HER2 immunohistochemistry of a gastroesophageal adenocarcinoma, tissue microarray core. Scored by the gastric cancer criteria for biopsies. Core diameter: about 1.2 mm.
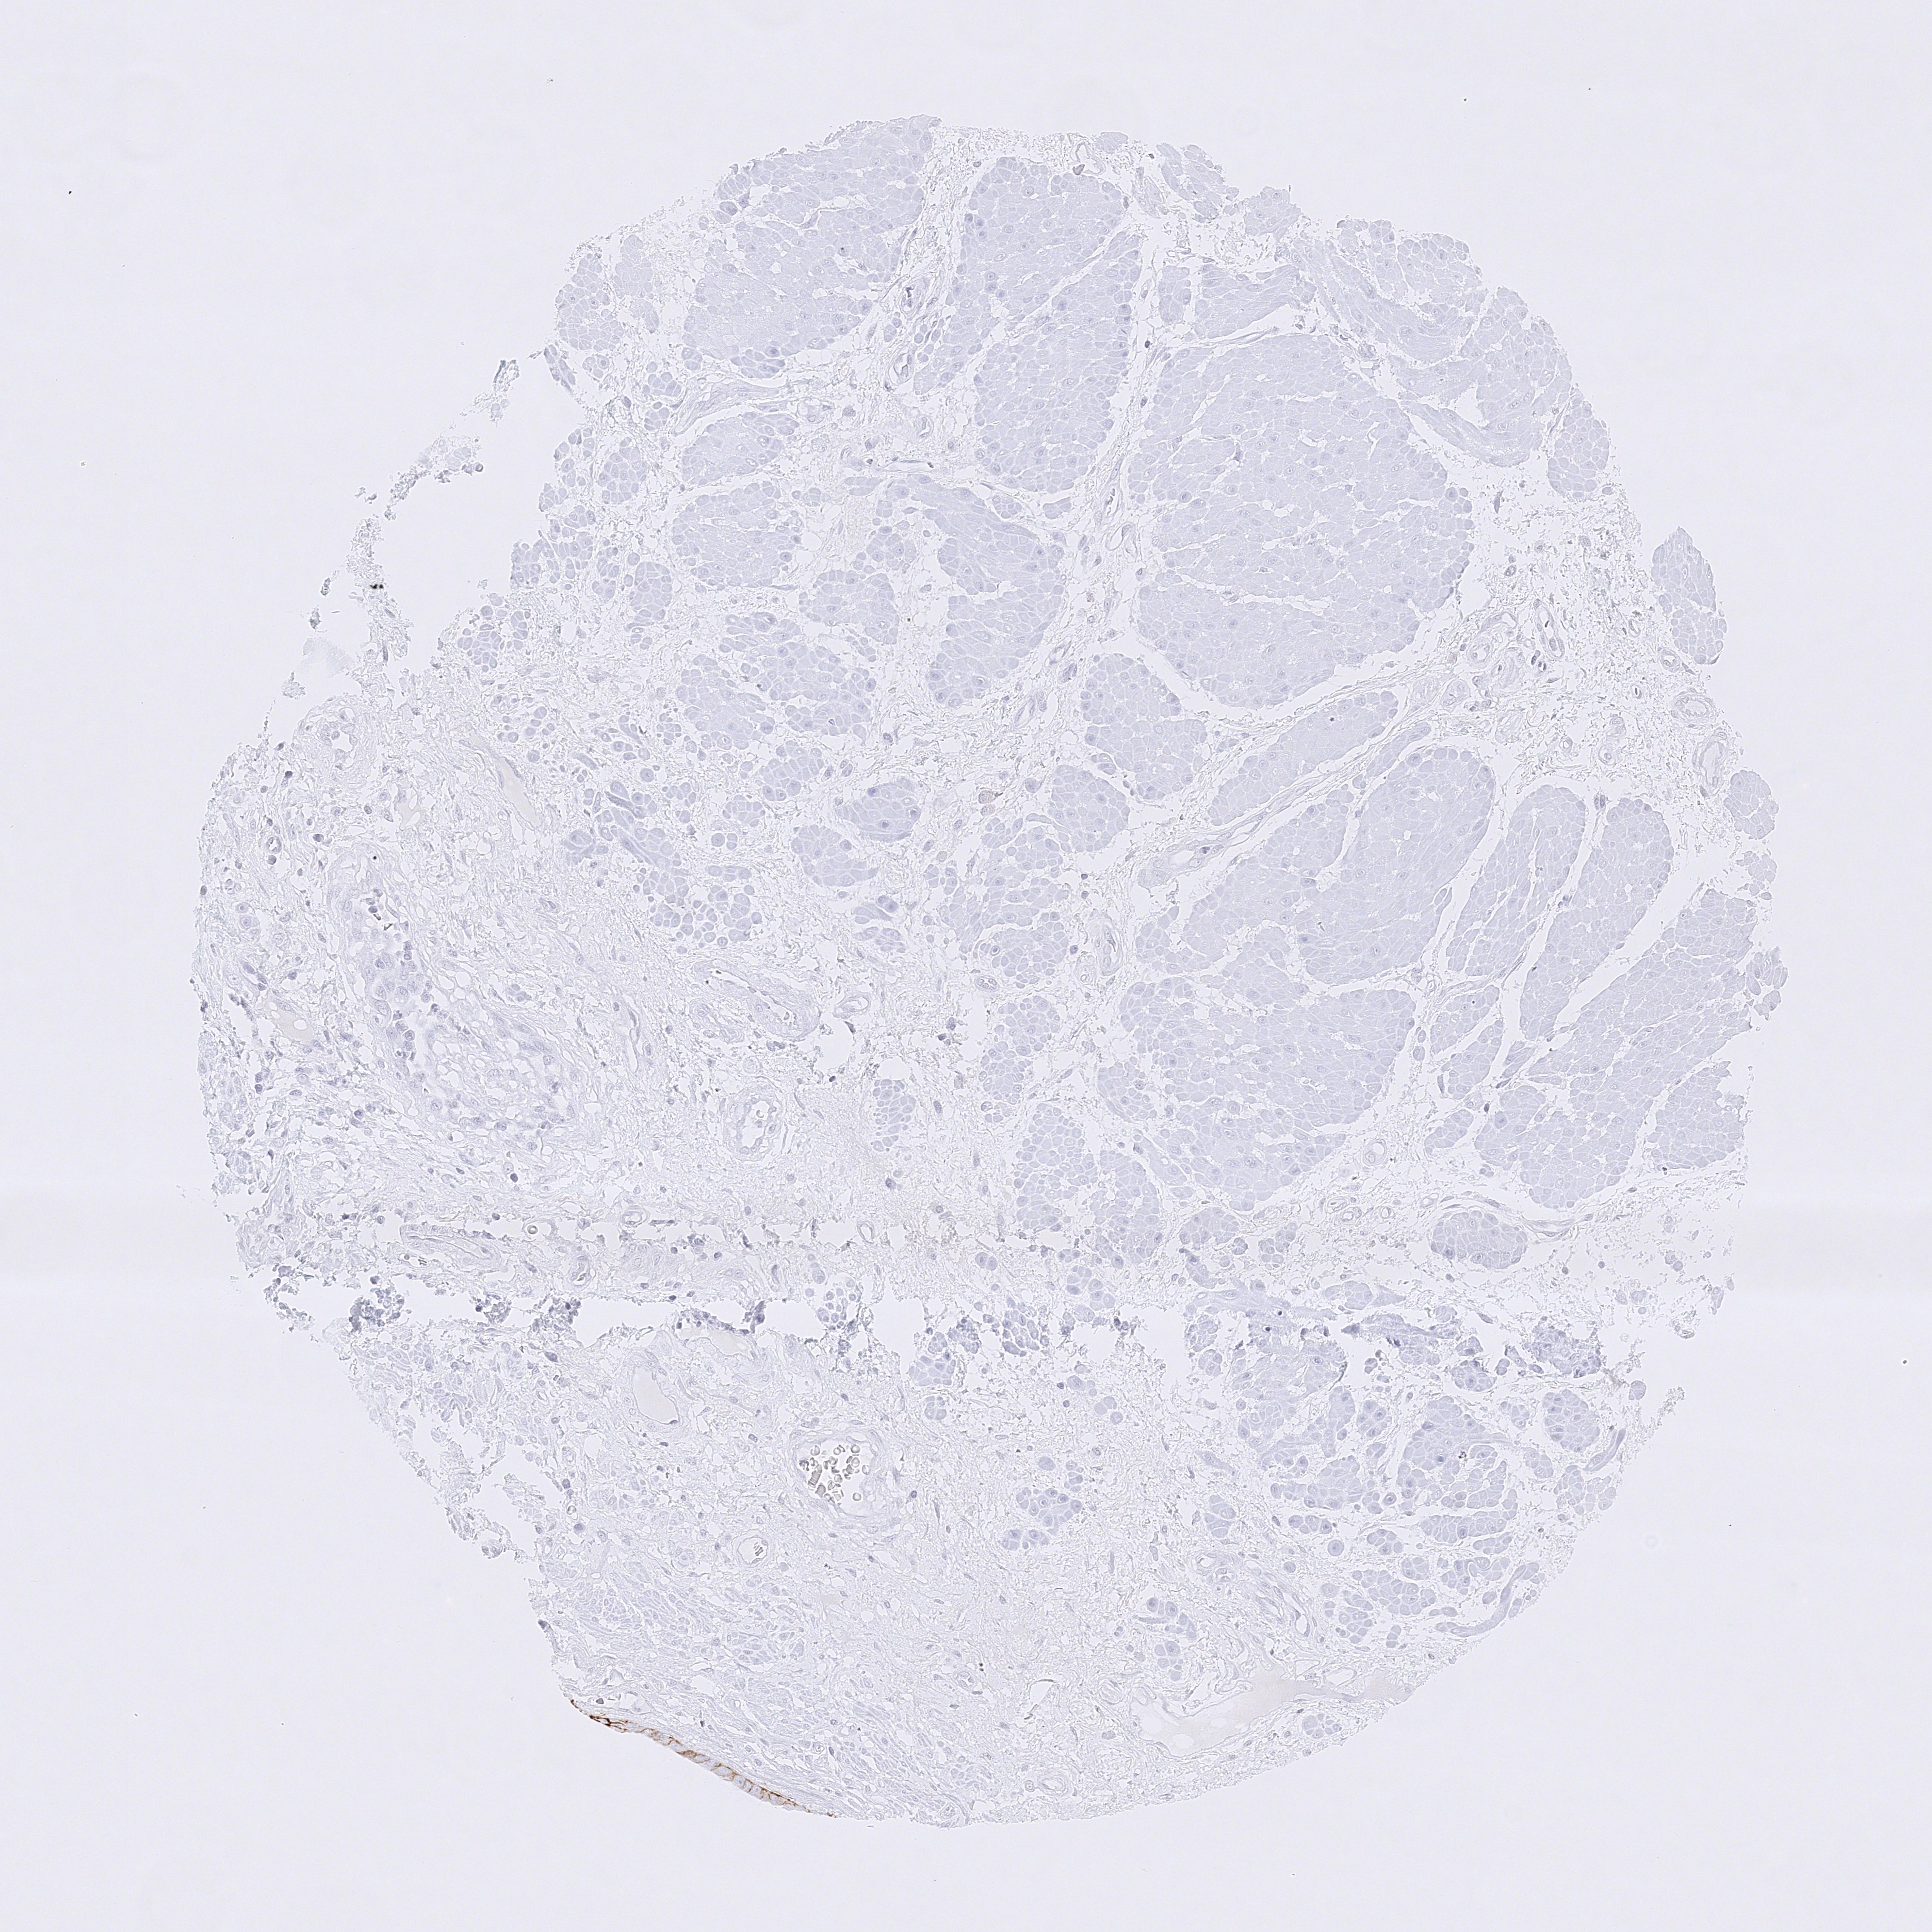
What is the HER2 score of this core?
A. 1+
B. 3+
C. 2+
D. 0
D. 0